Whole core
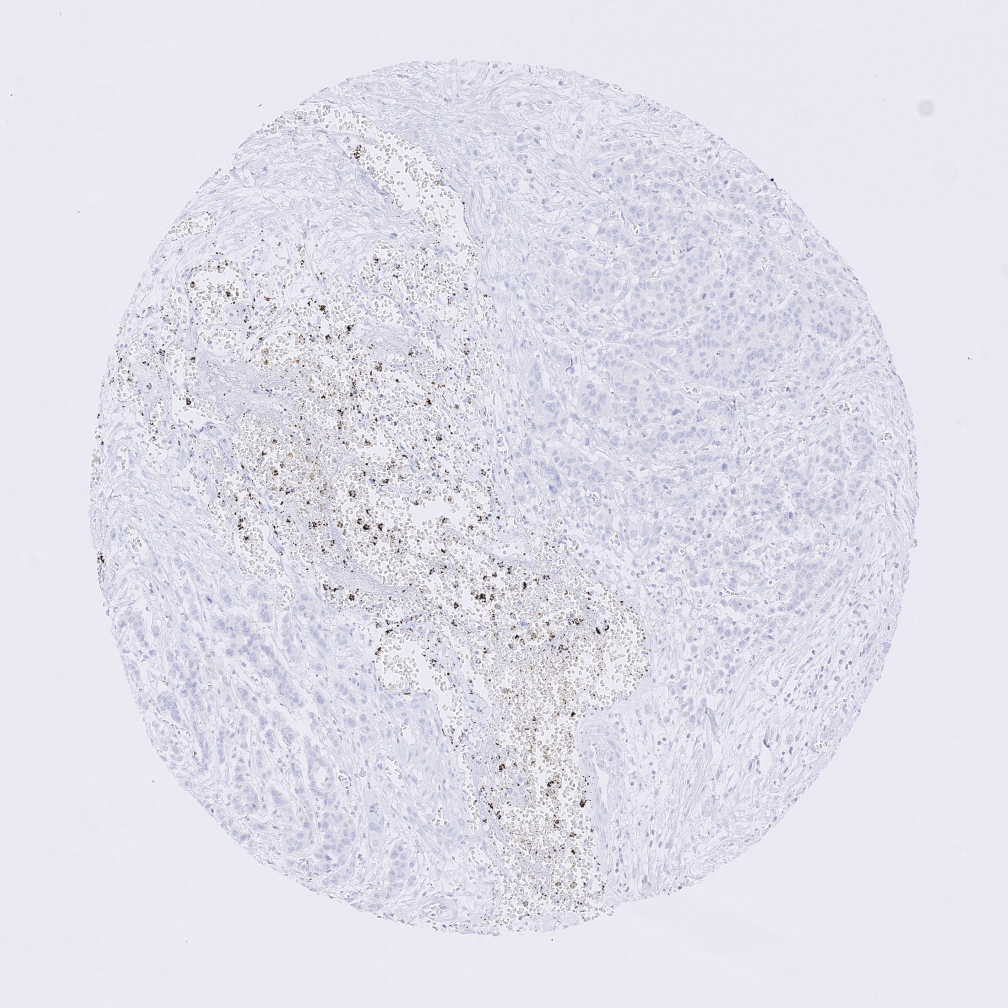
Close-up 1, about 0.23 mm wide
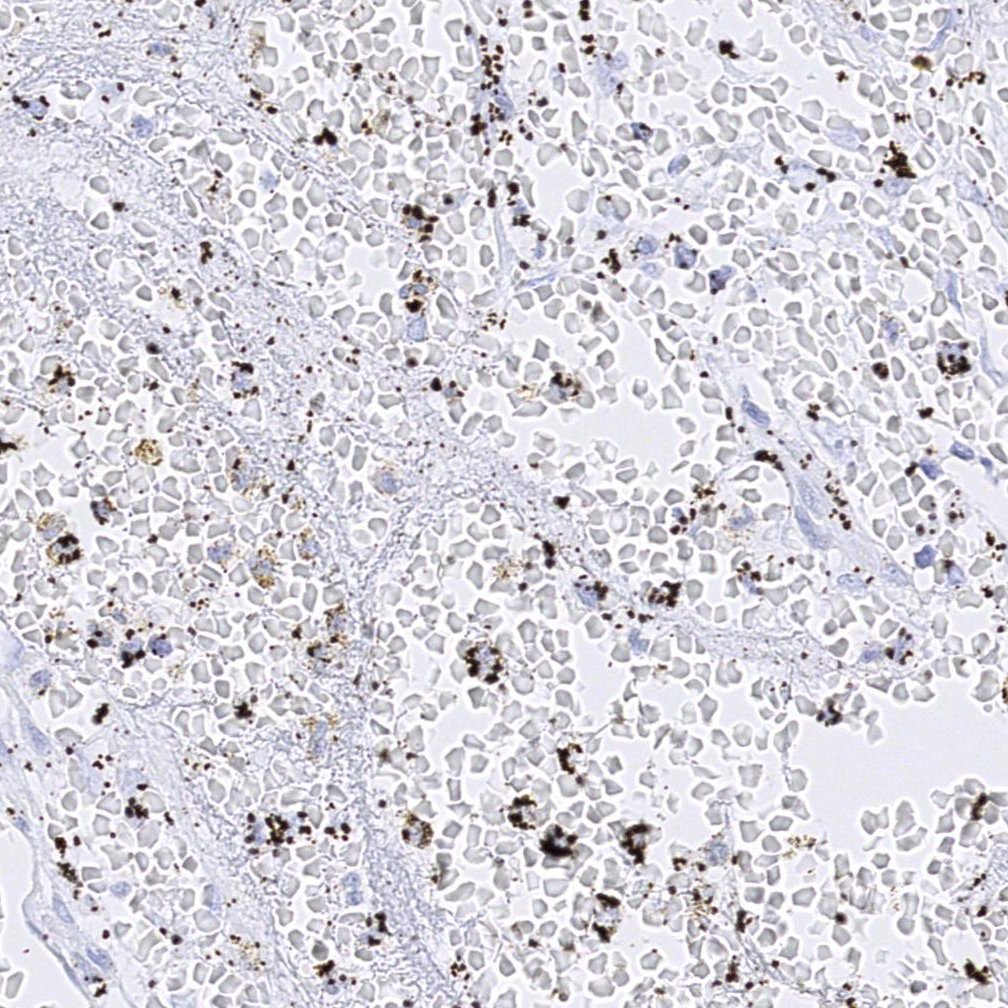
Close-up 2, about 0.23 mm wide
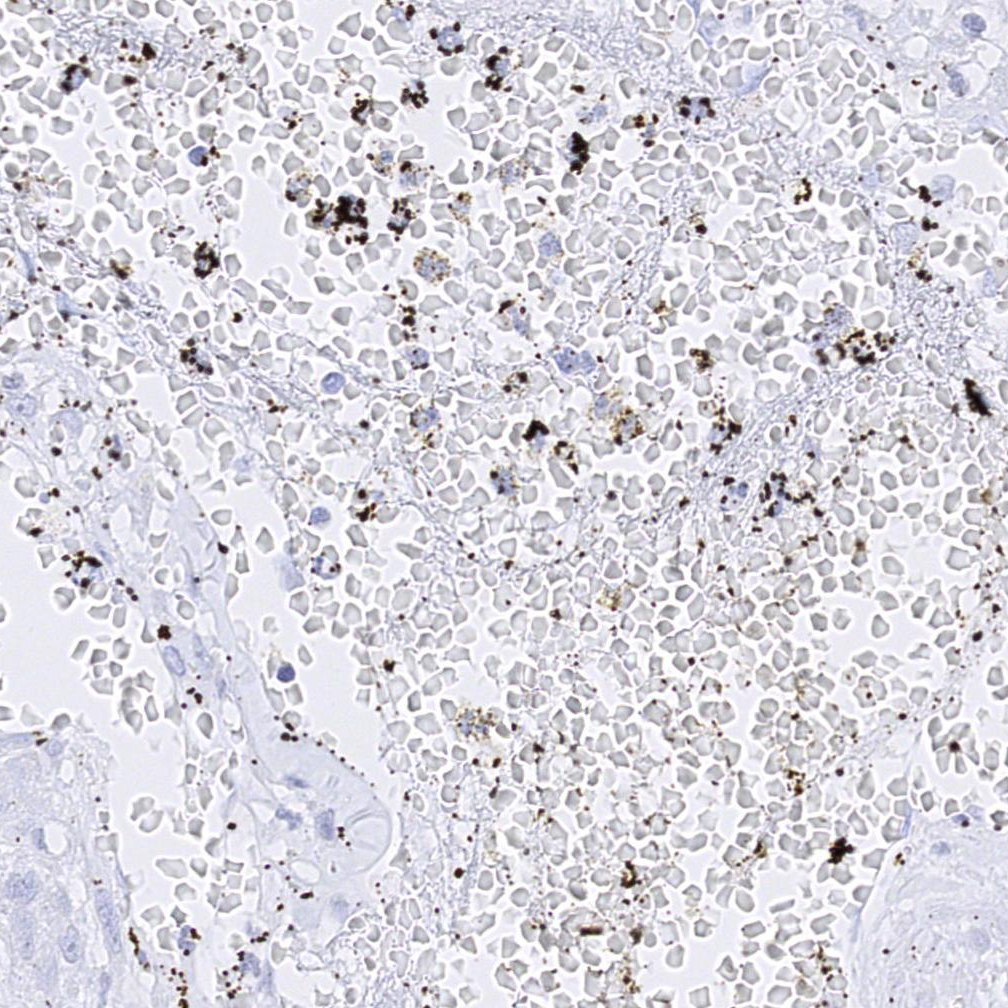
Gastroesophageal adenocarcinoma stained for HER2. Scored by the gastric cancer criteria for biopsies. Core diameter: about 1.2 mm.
IHC score: 0
Interpretation: negative